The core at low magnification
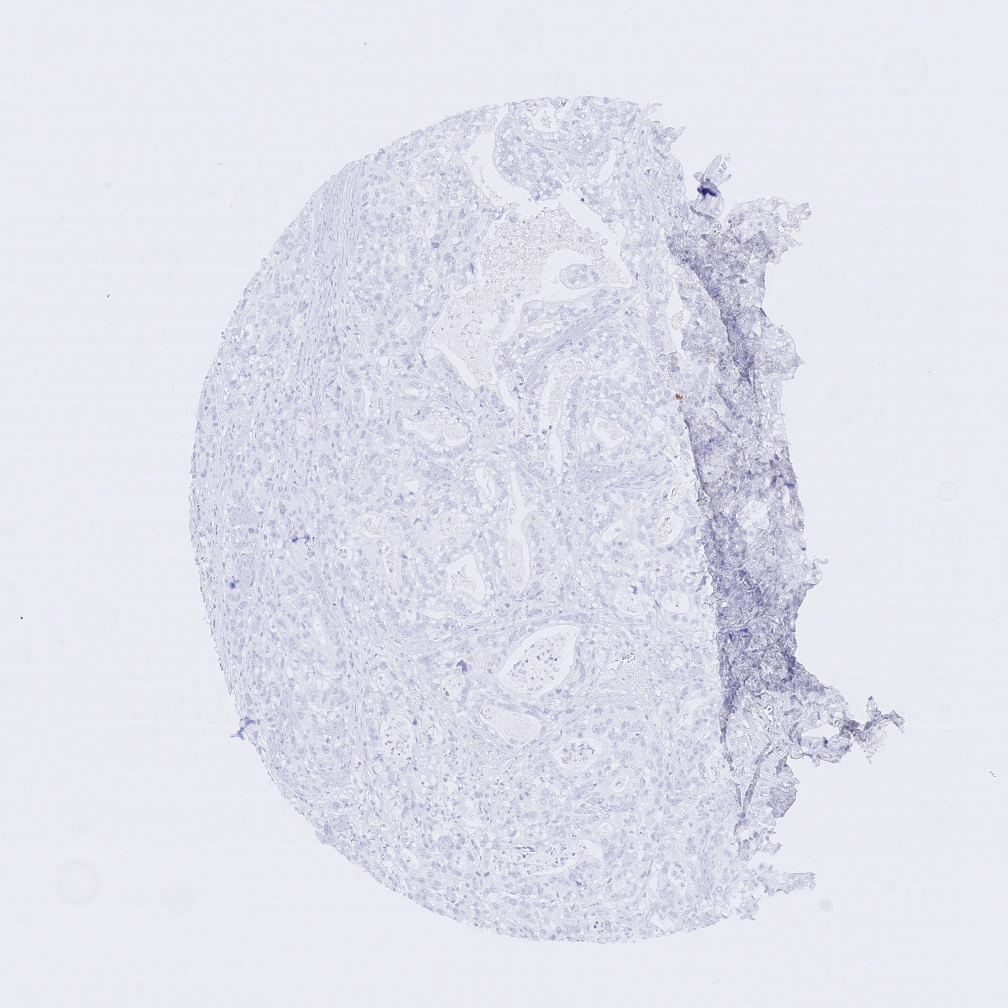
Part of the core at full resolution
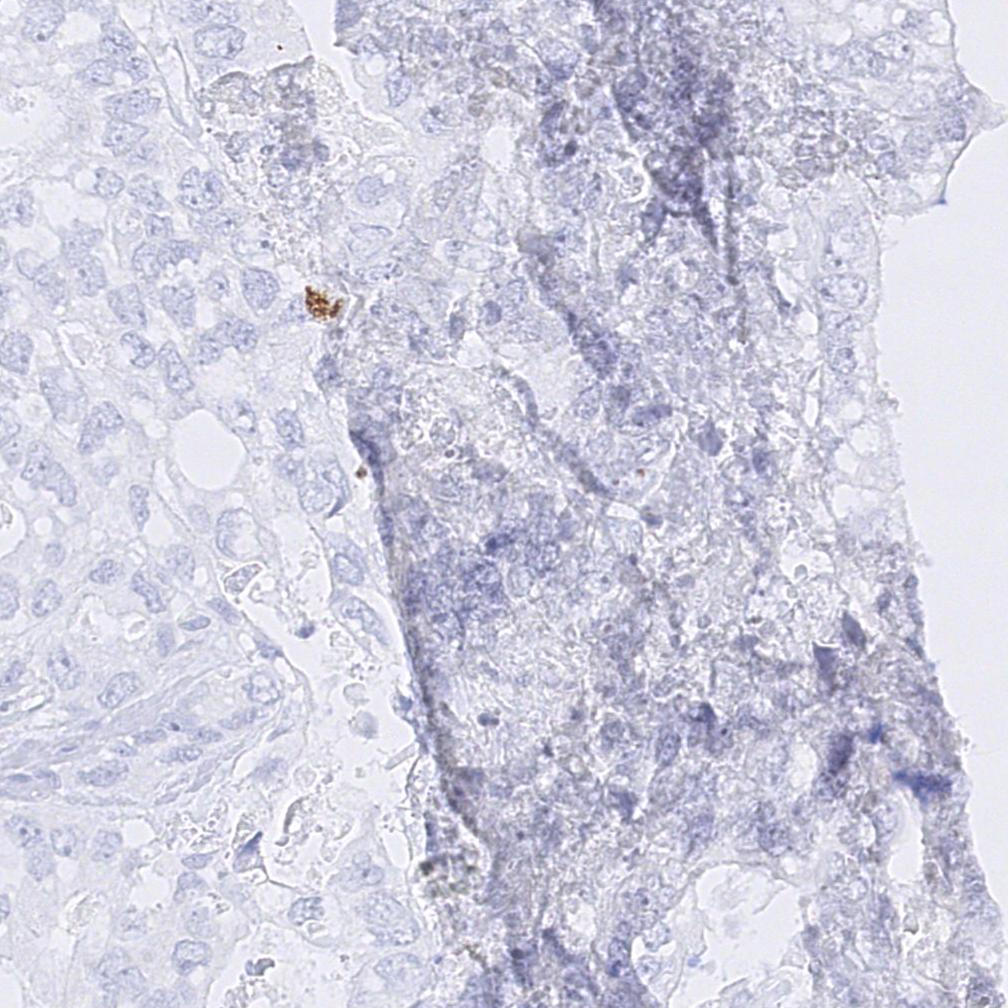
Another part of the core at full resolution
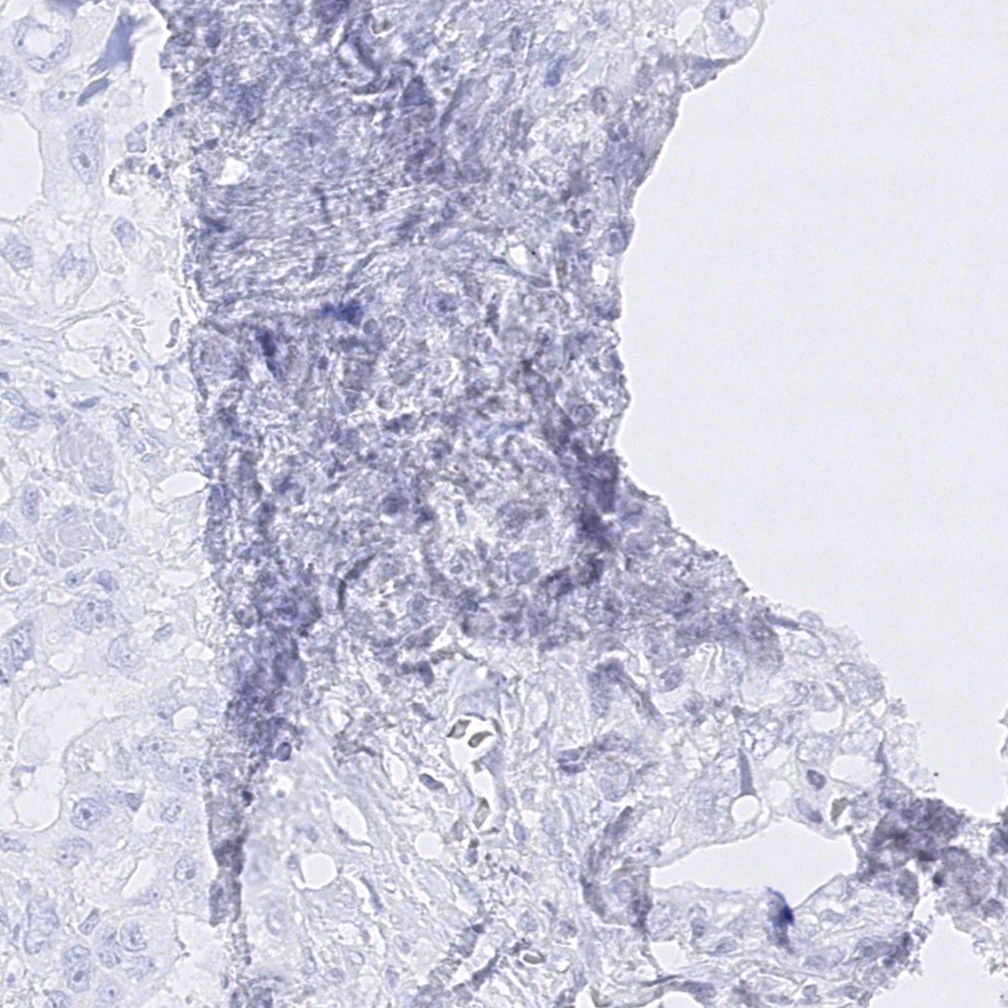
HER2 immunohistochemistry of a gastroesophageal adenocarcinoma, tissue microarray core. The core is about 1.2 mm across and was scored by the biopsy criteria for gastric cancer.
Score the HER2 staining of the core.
Score 0, which is negative.